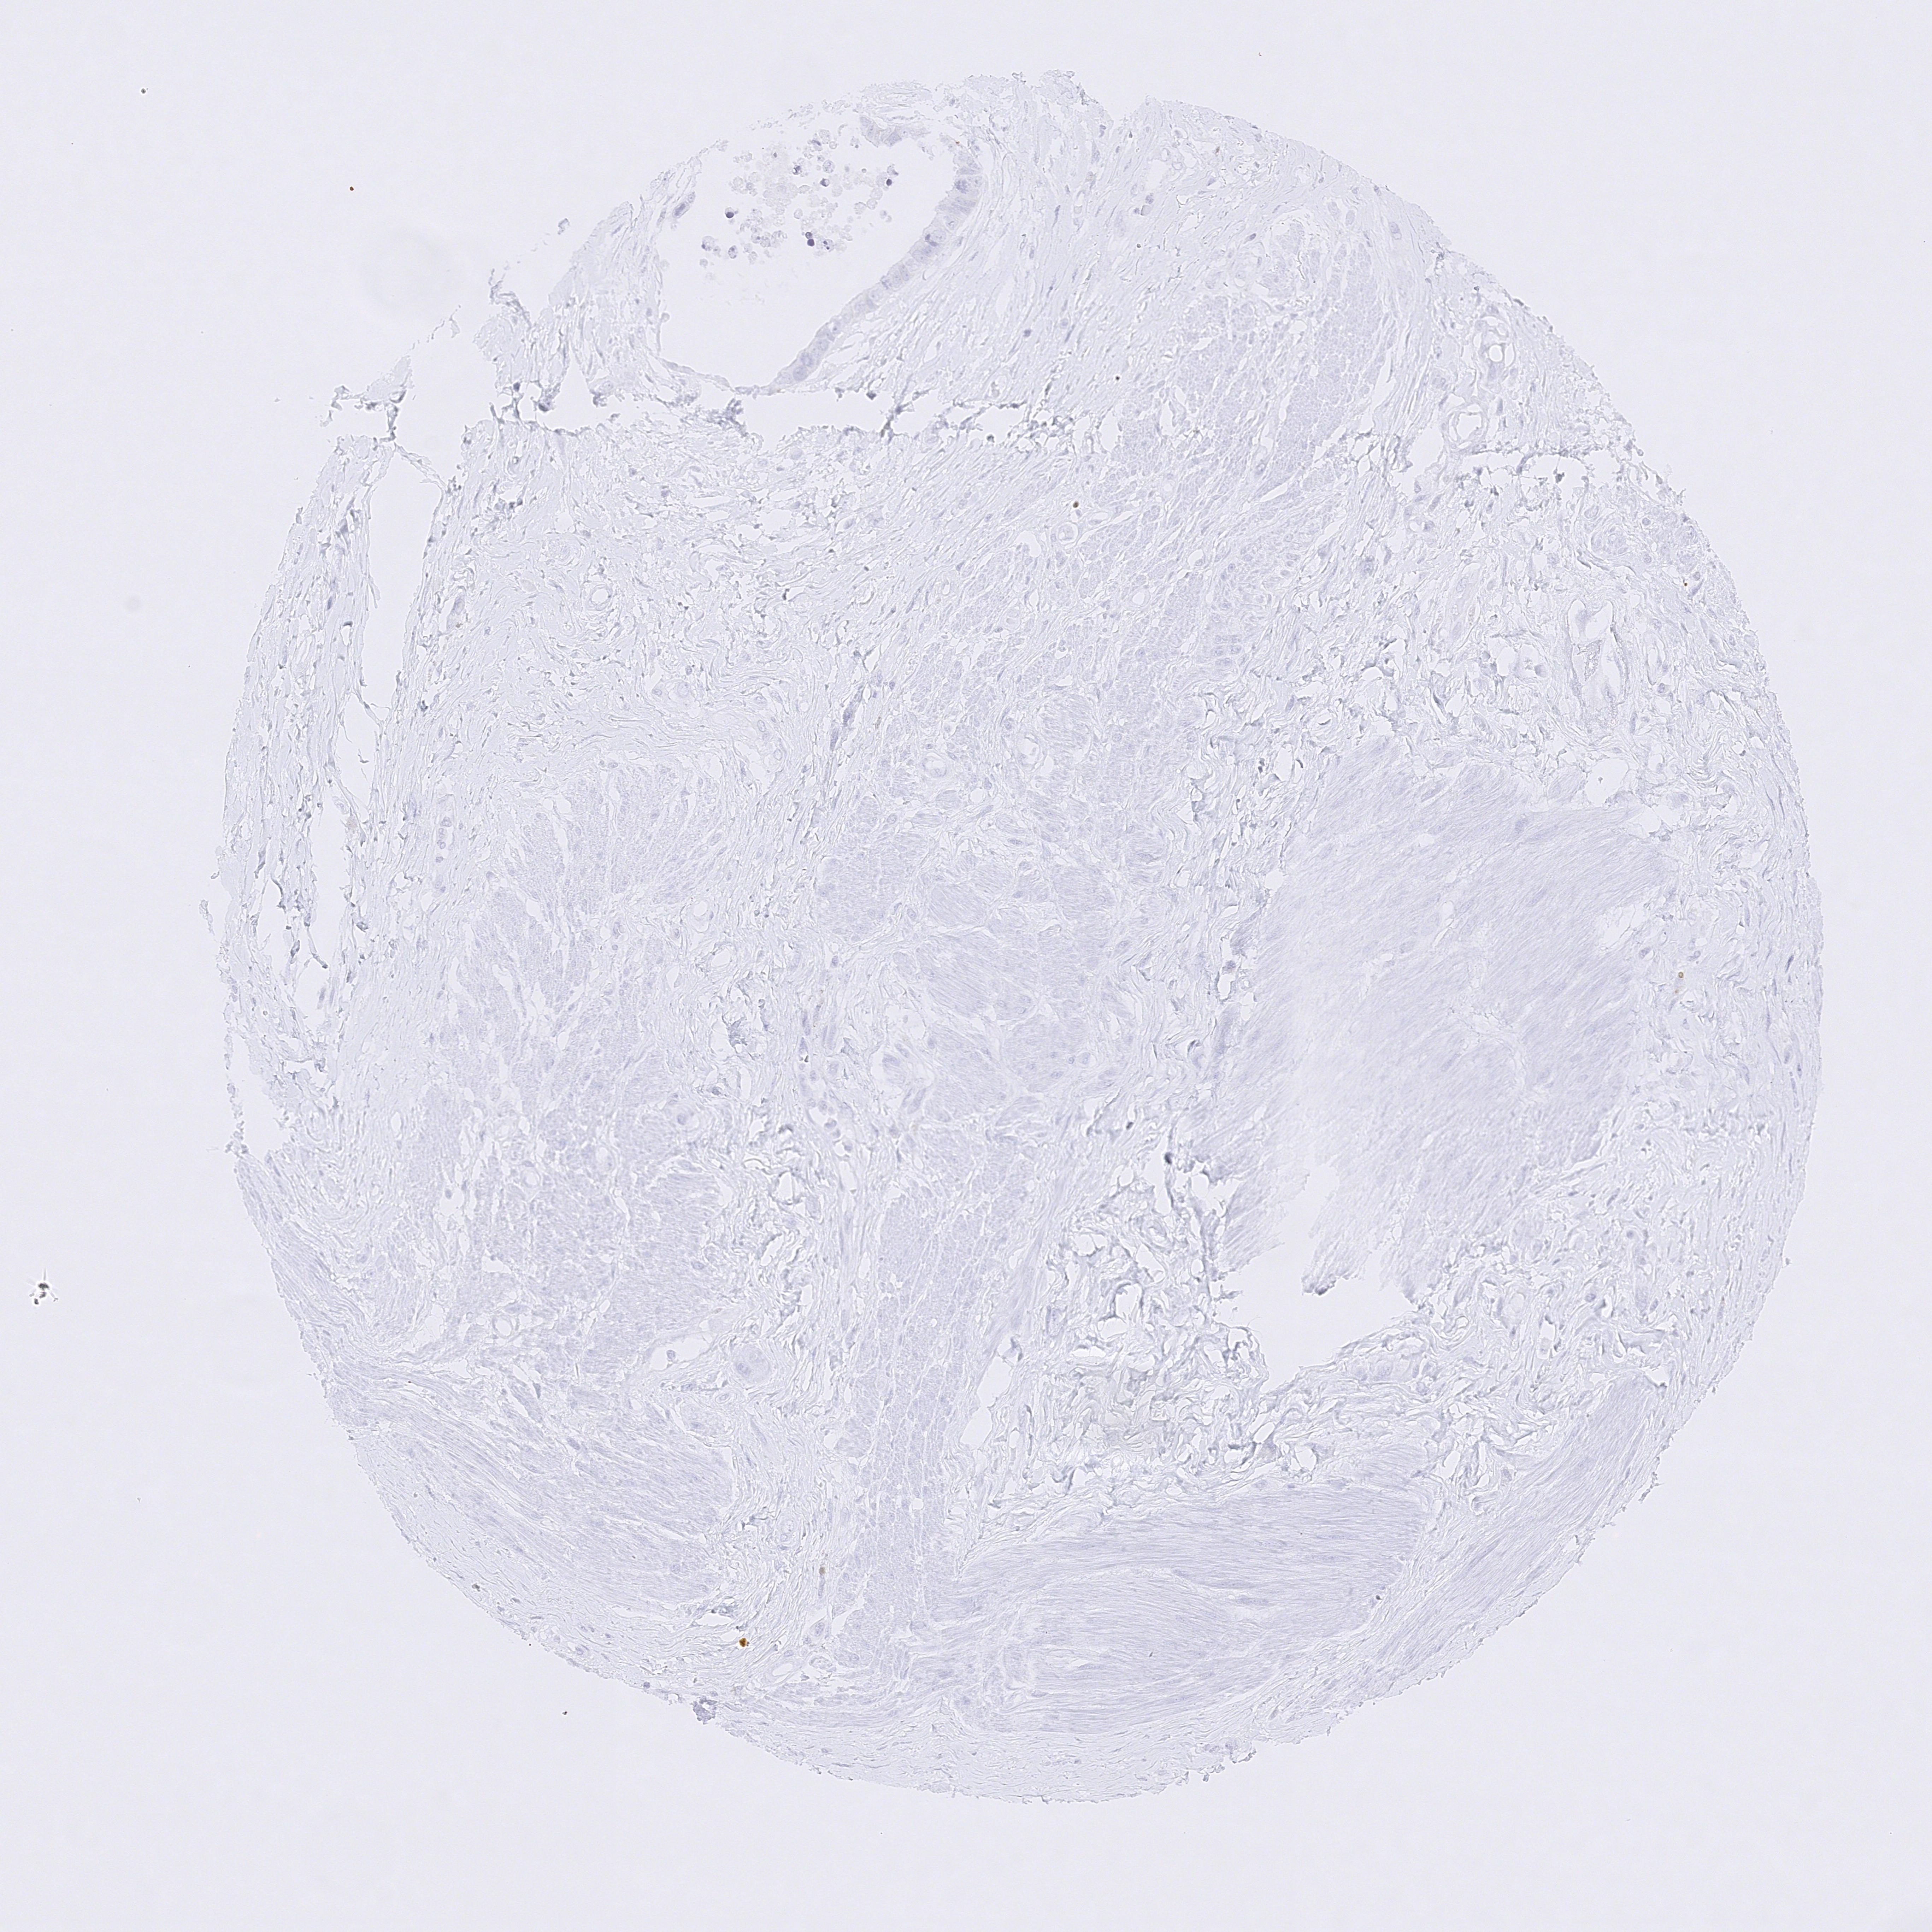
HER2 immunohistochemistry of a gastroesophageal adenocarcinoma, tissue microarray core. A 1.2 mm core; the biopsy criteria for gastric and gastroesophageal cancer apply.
IHC score: 0
Interpretation: negative